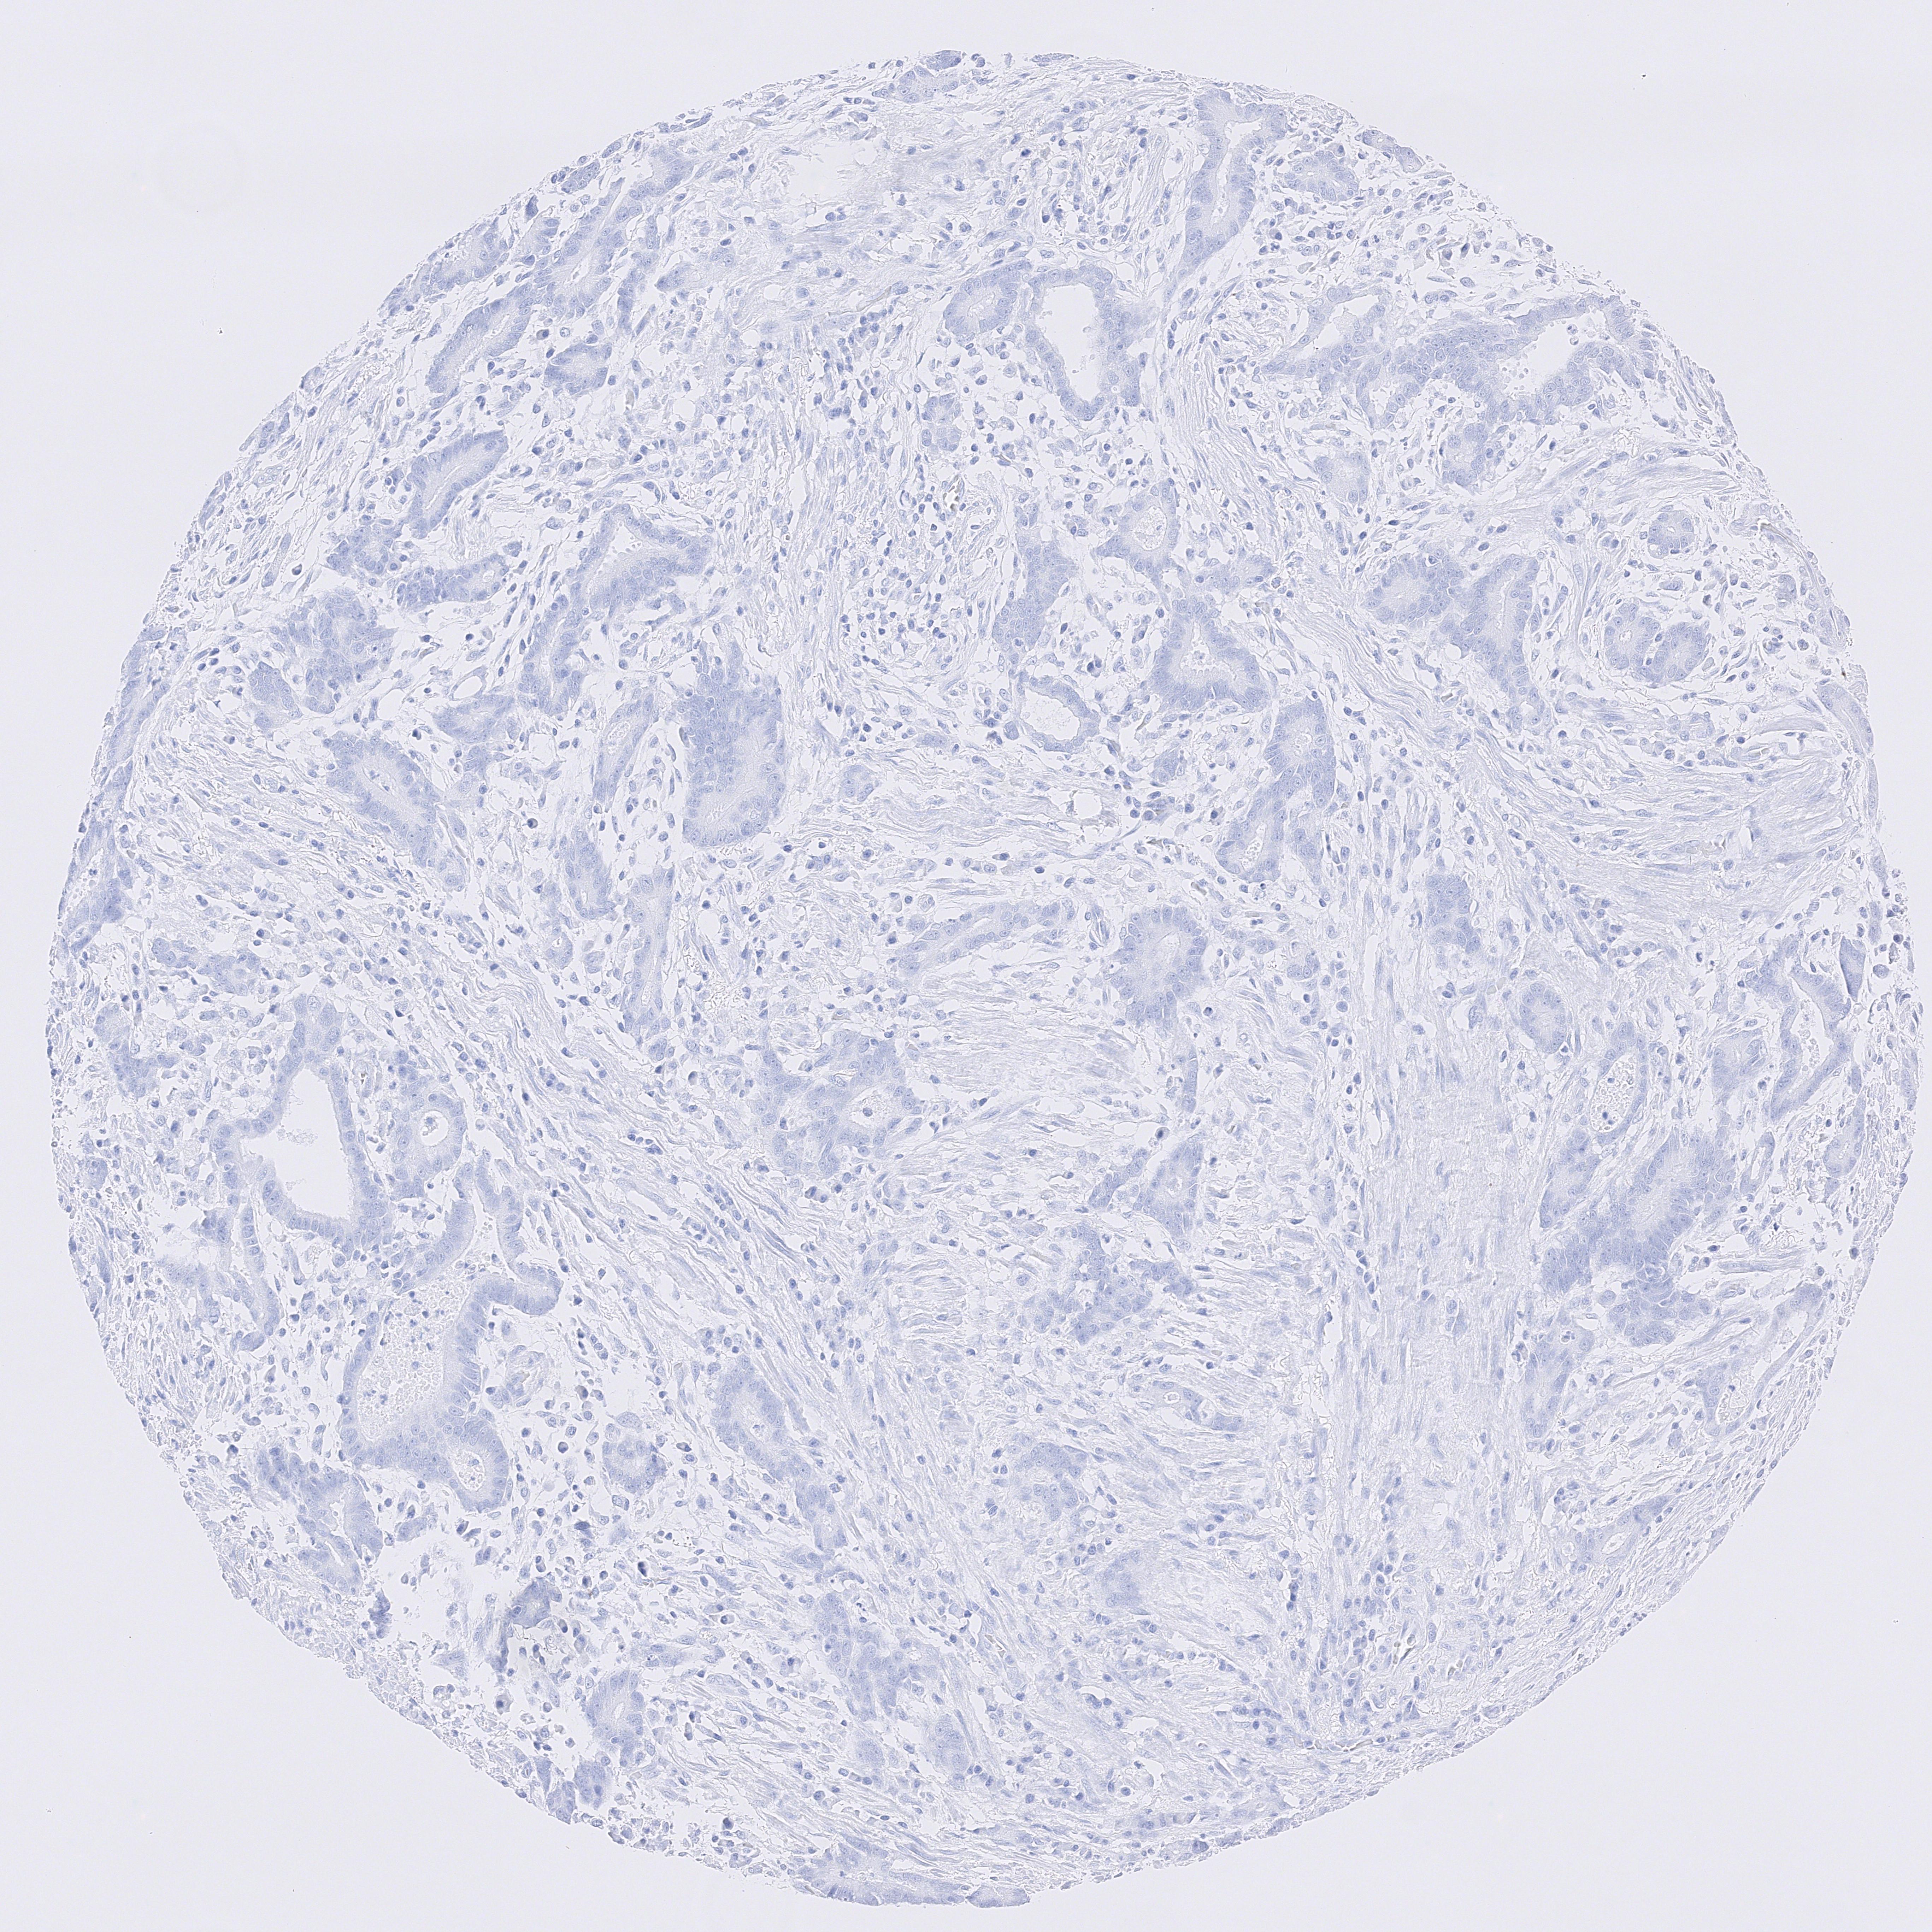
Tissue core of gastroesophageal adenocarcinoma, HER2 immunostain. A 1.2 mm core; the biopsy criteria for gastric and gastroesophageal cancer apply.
IHC score: 0, negative. This score means no group of 5 or more tumor cells with membrane staining.